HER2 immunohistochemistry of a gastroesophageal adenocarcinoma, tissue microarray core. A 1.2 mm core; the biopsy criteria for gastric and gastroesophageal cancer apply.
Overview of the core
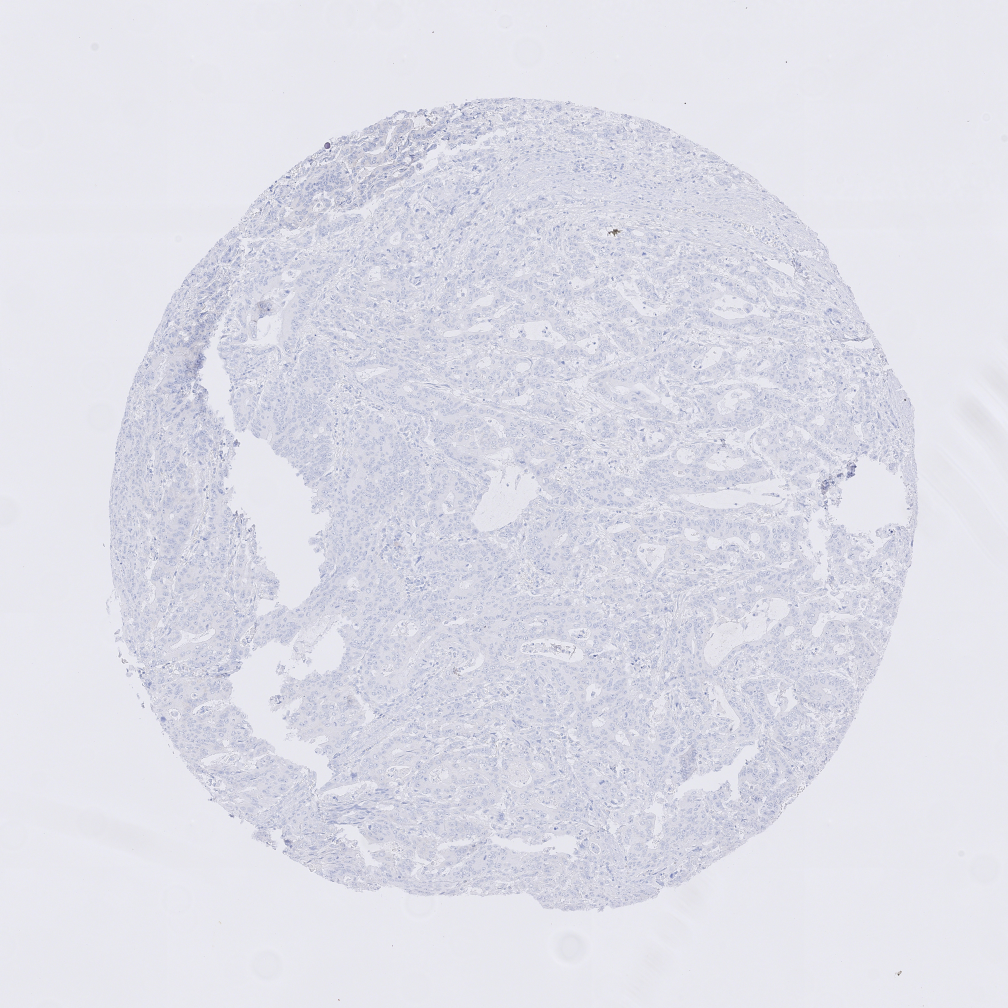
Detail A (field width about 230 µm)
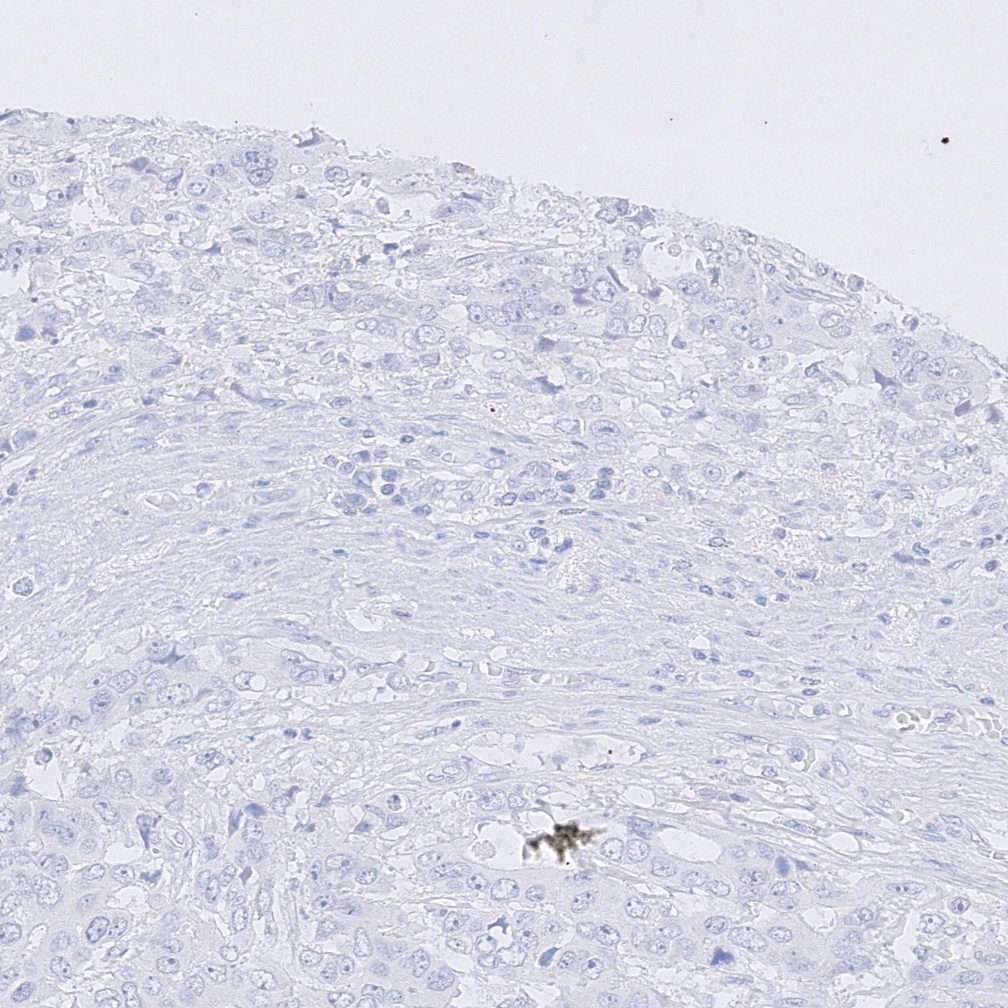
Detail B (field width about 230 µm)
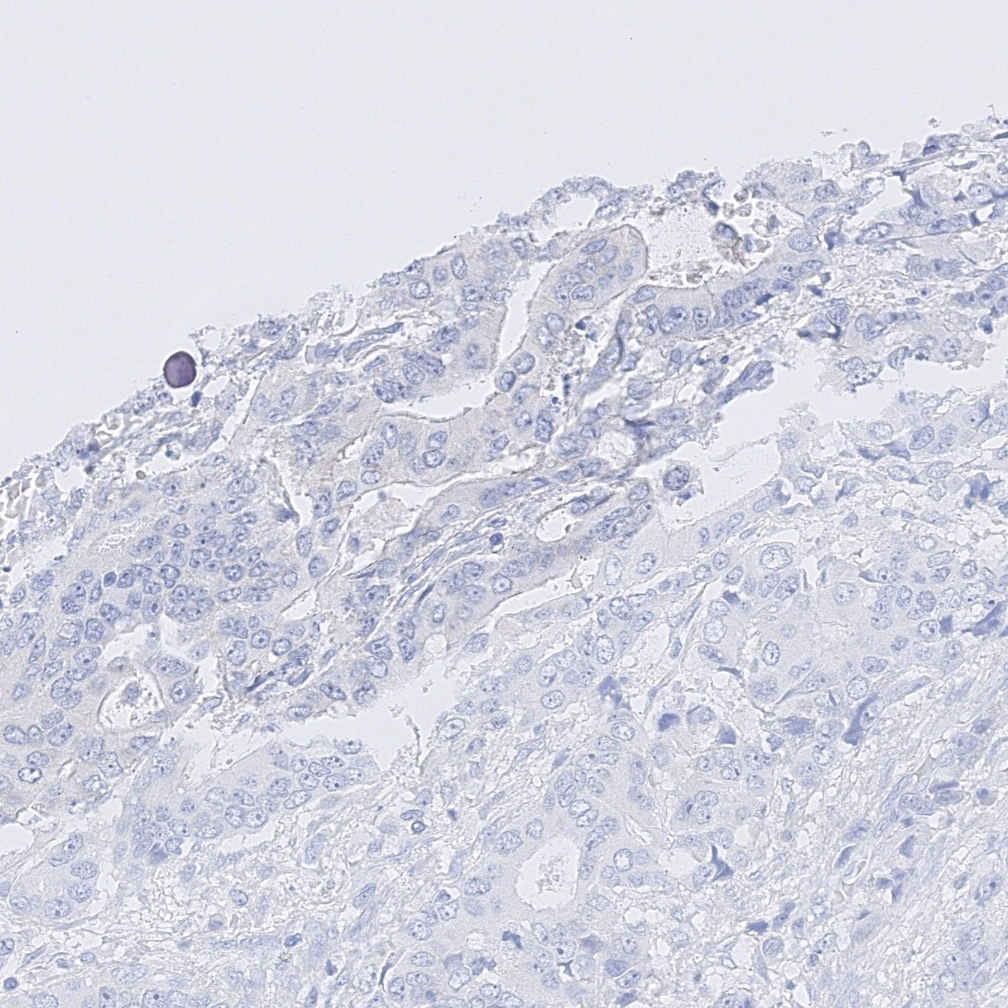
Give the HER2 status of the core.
The core is HER2-negative.